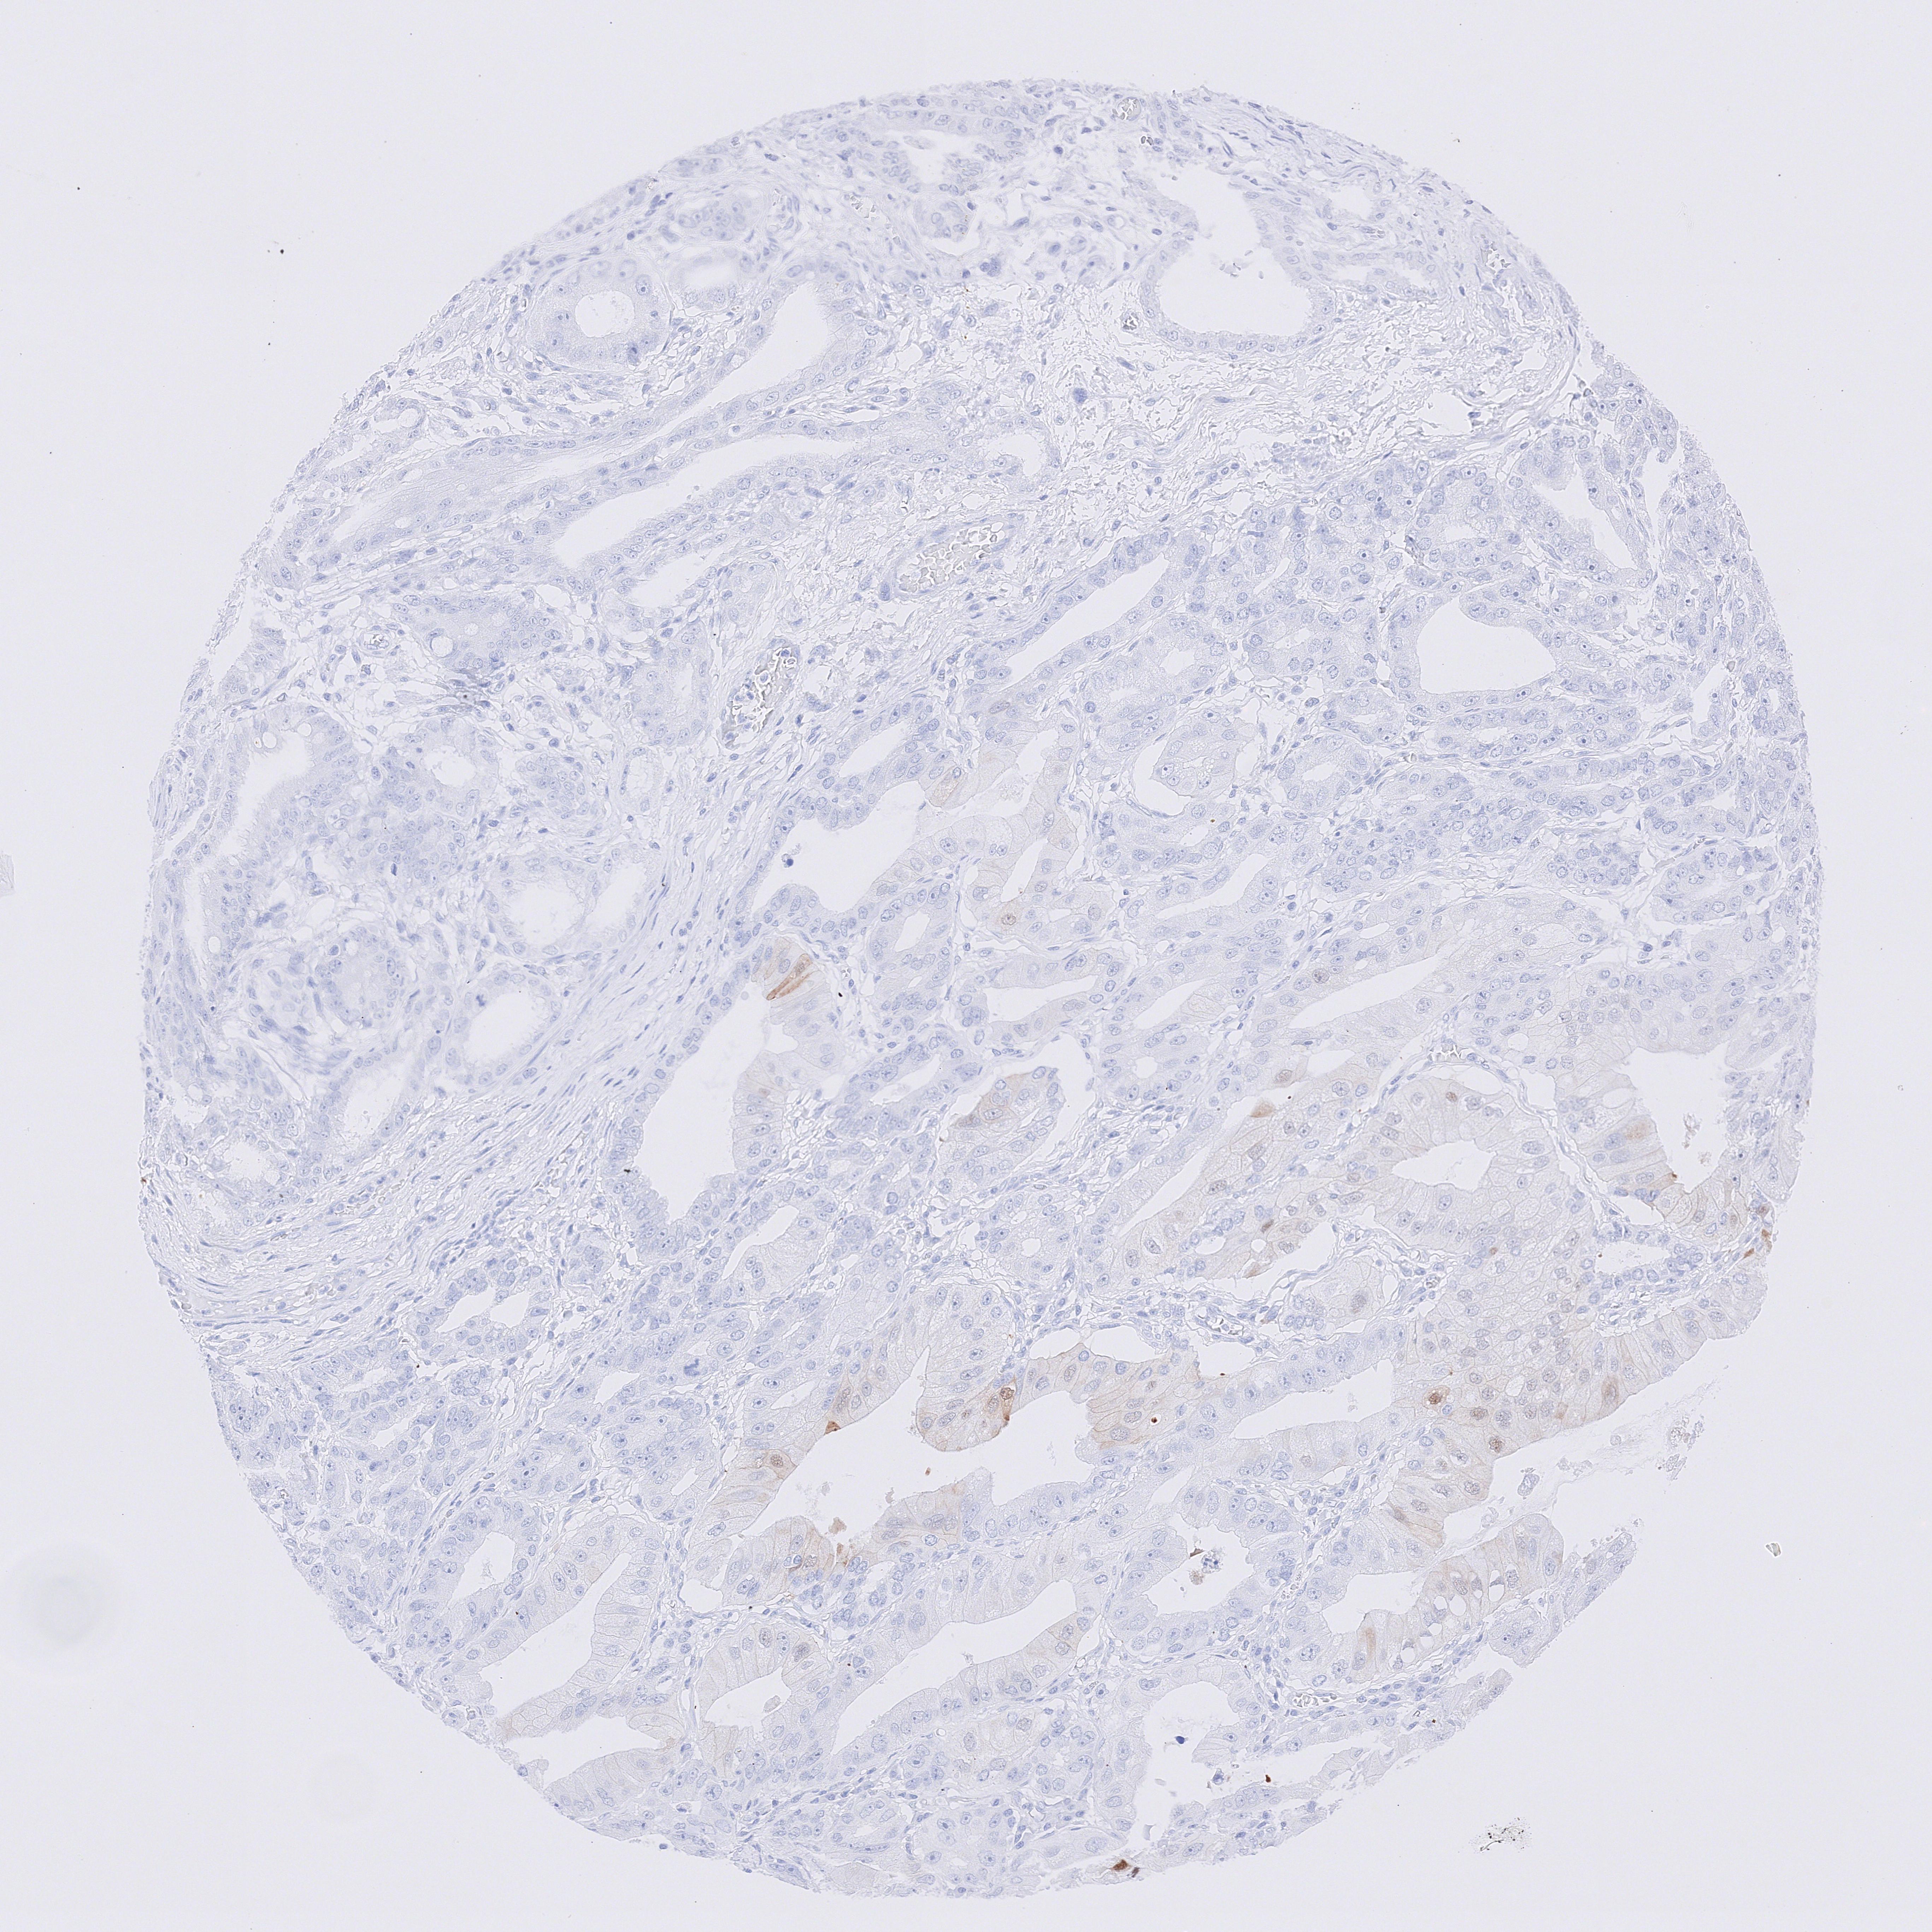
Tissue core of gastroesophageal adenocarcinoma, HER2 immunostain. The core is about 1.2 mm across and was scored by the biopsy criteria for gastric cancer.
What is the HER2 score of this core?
Negative for HER2 by immunohistochemistry (score 1+).